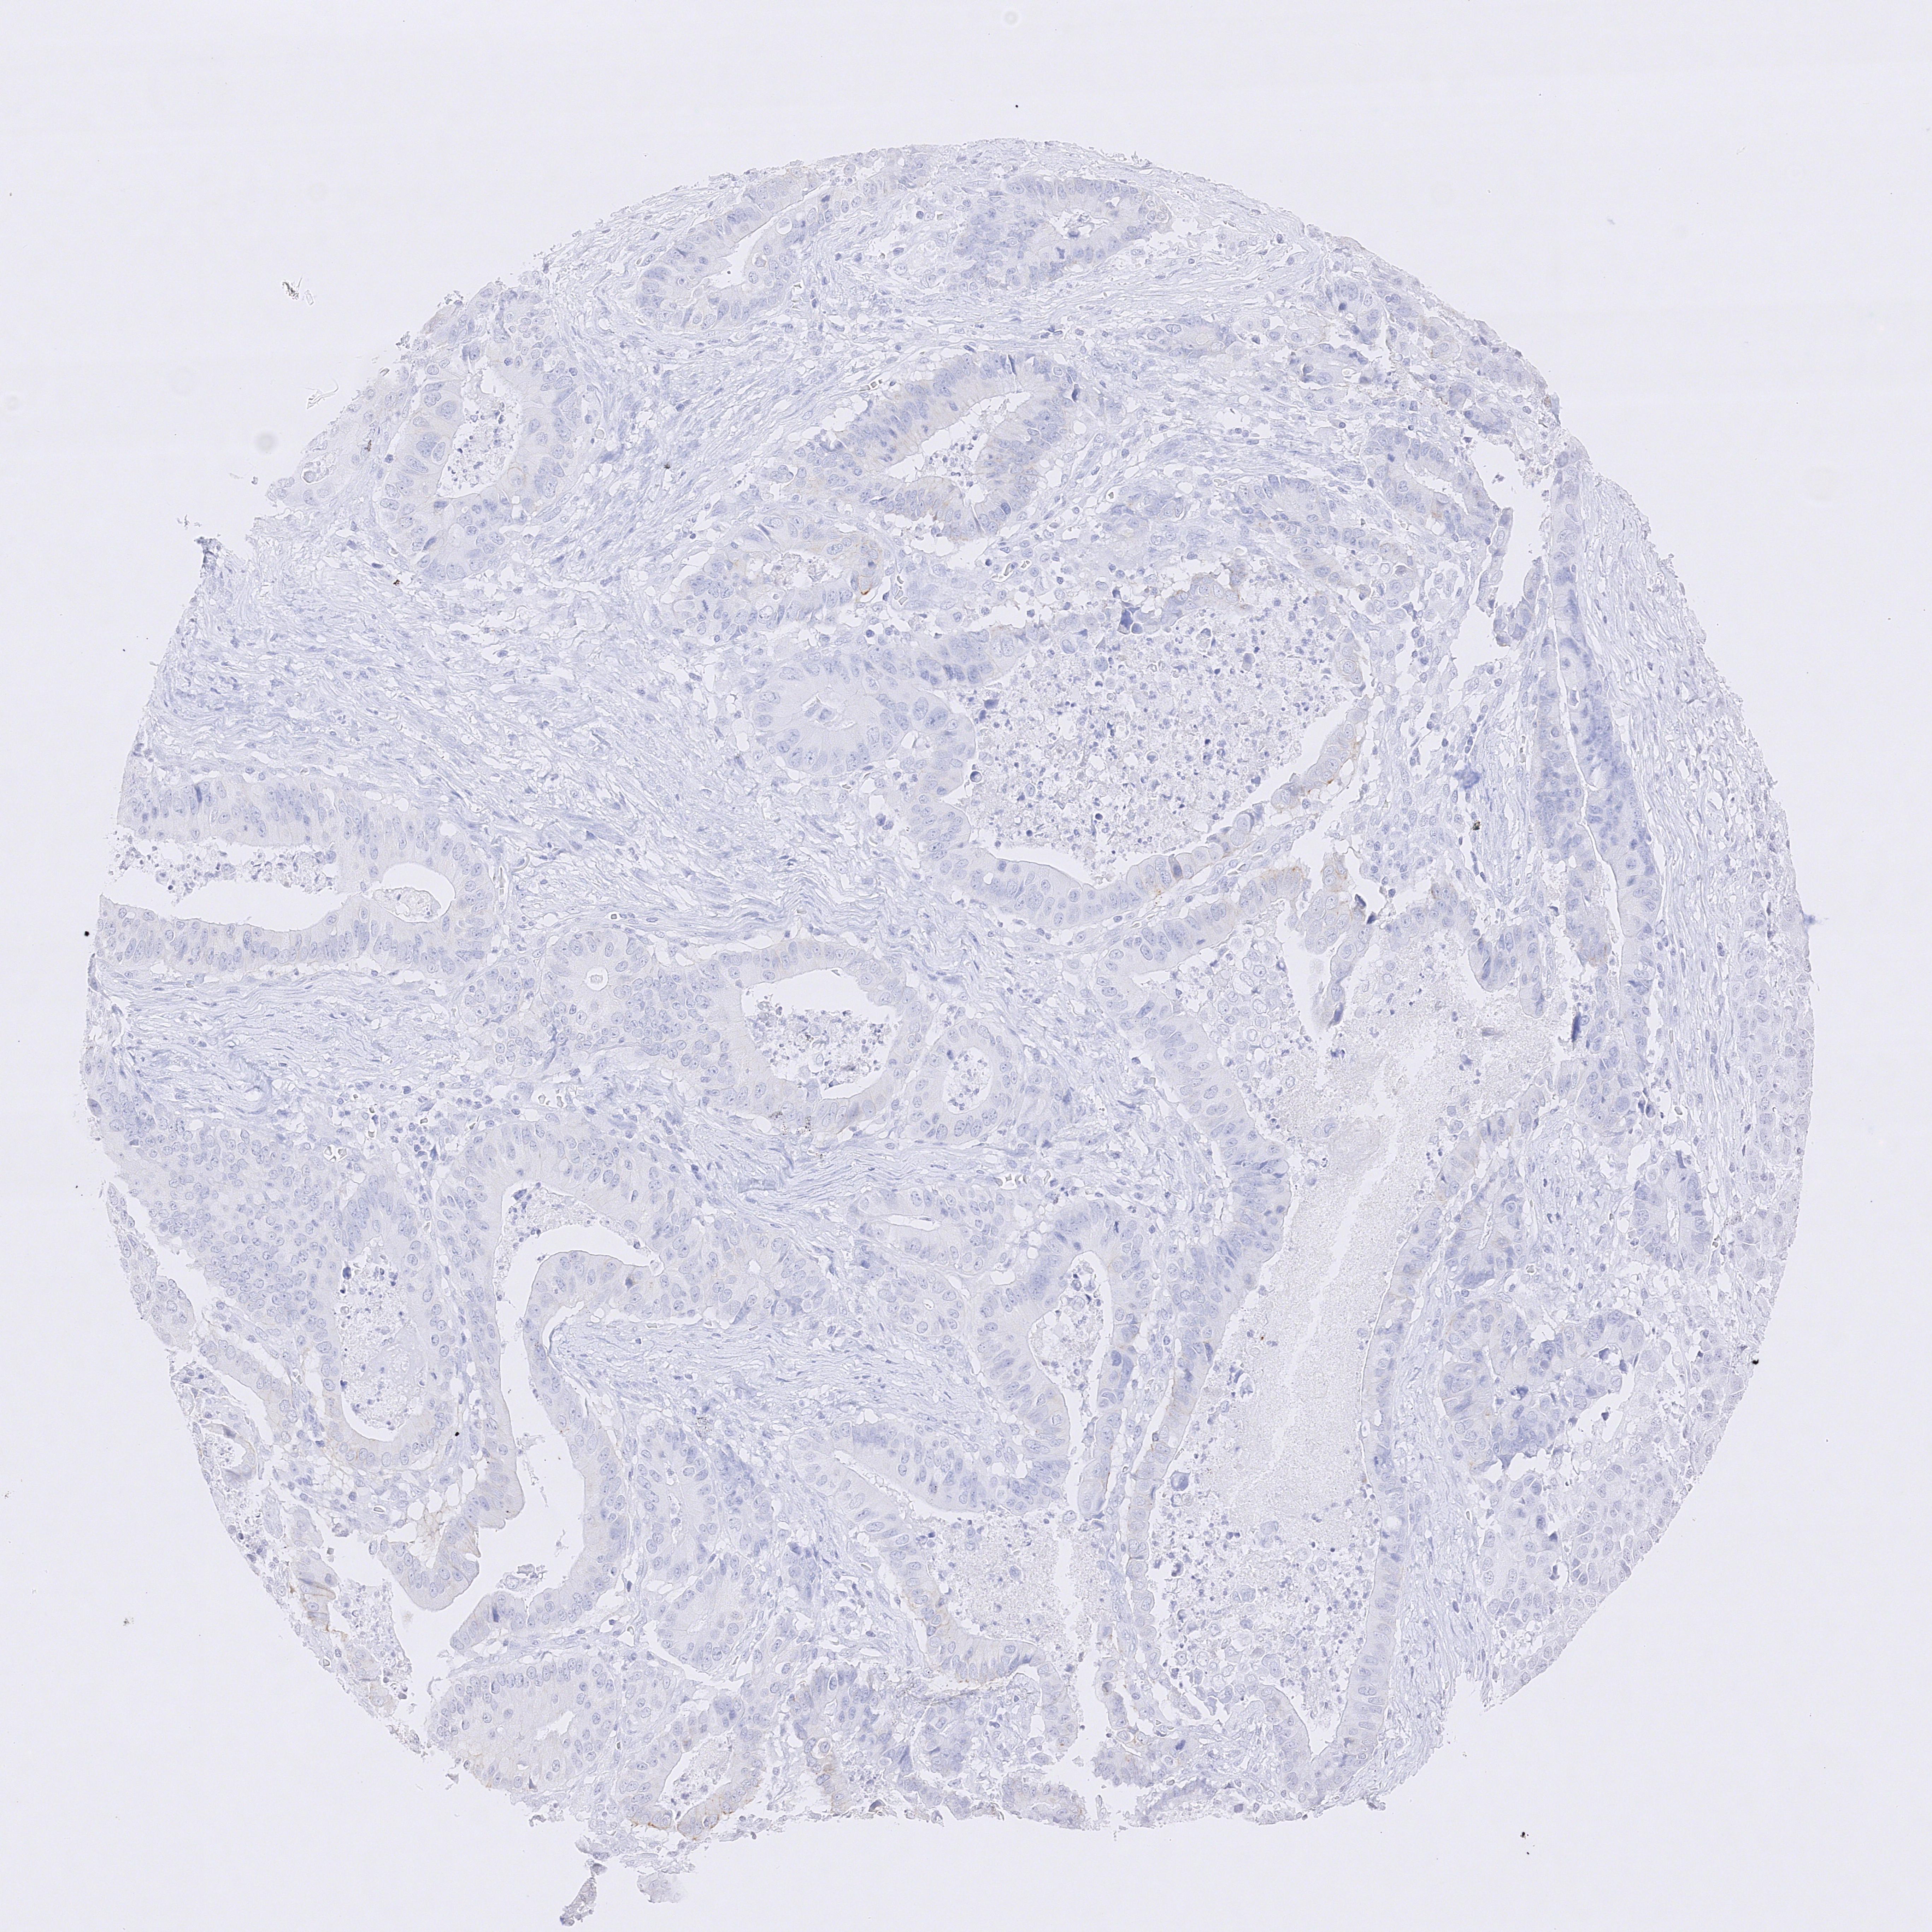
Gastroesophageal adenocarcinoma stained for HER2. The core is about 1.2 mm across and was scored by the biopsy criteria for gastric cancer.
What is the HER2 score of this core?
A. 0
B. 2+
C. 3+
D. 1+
A. 0